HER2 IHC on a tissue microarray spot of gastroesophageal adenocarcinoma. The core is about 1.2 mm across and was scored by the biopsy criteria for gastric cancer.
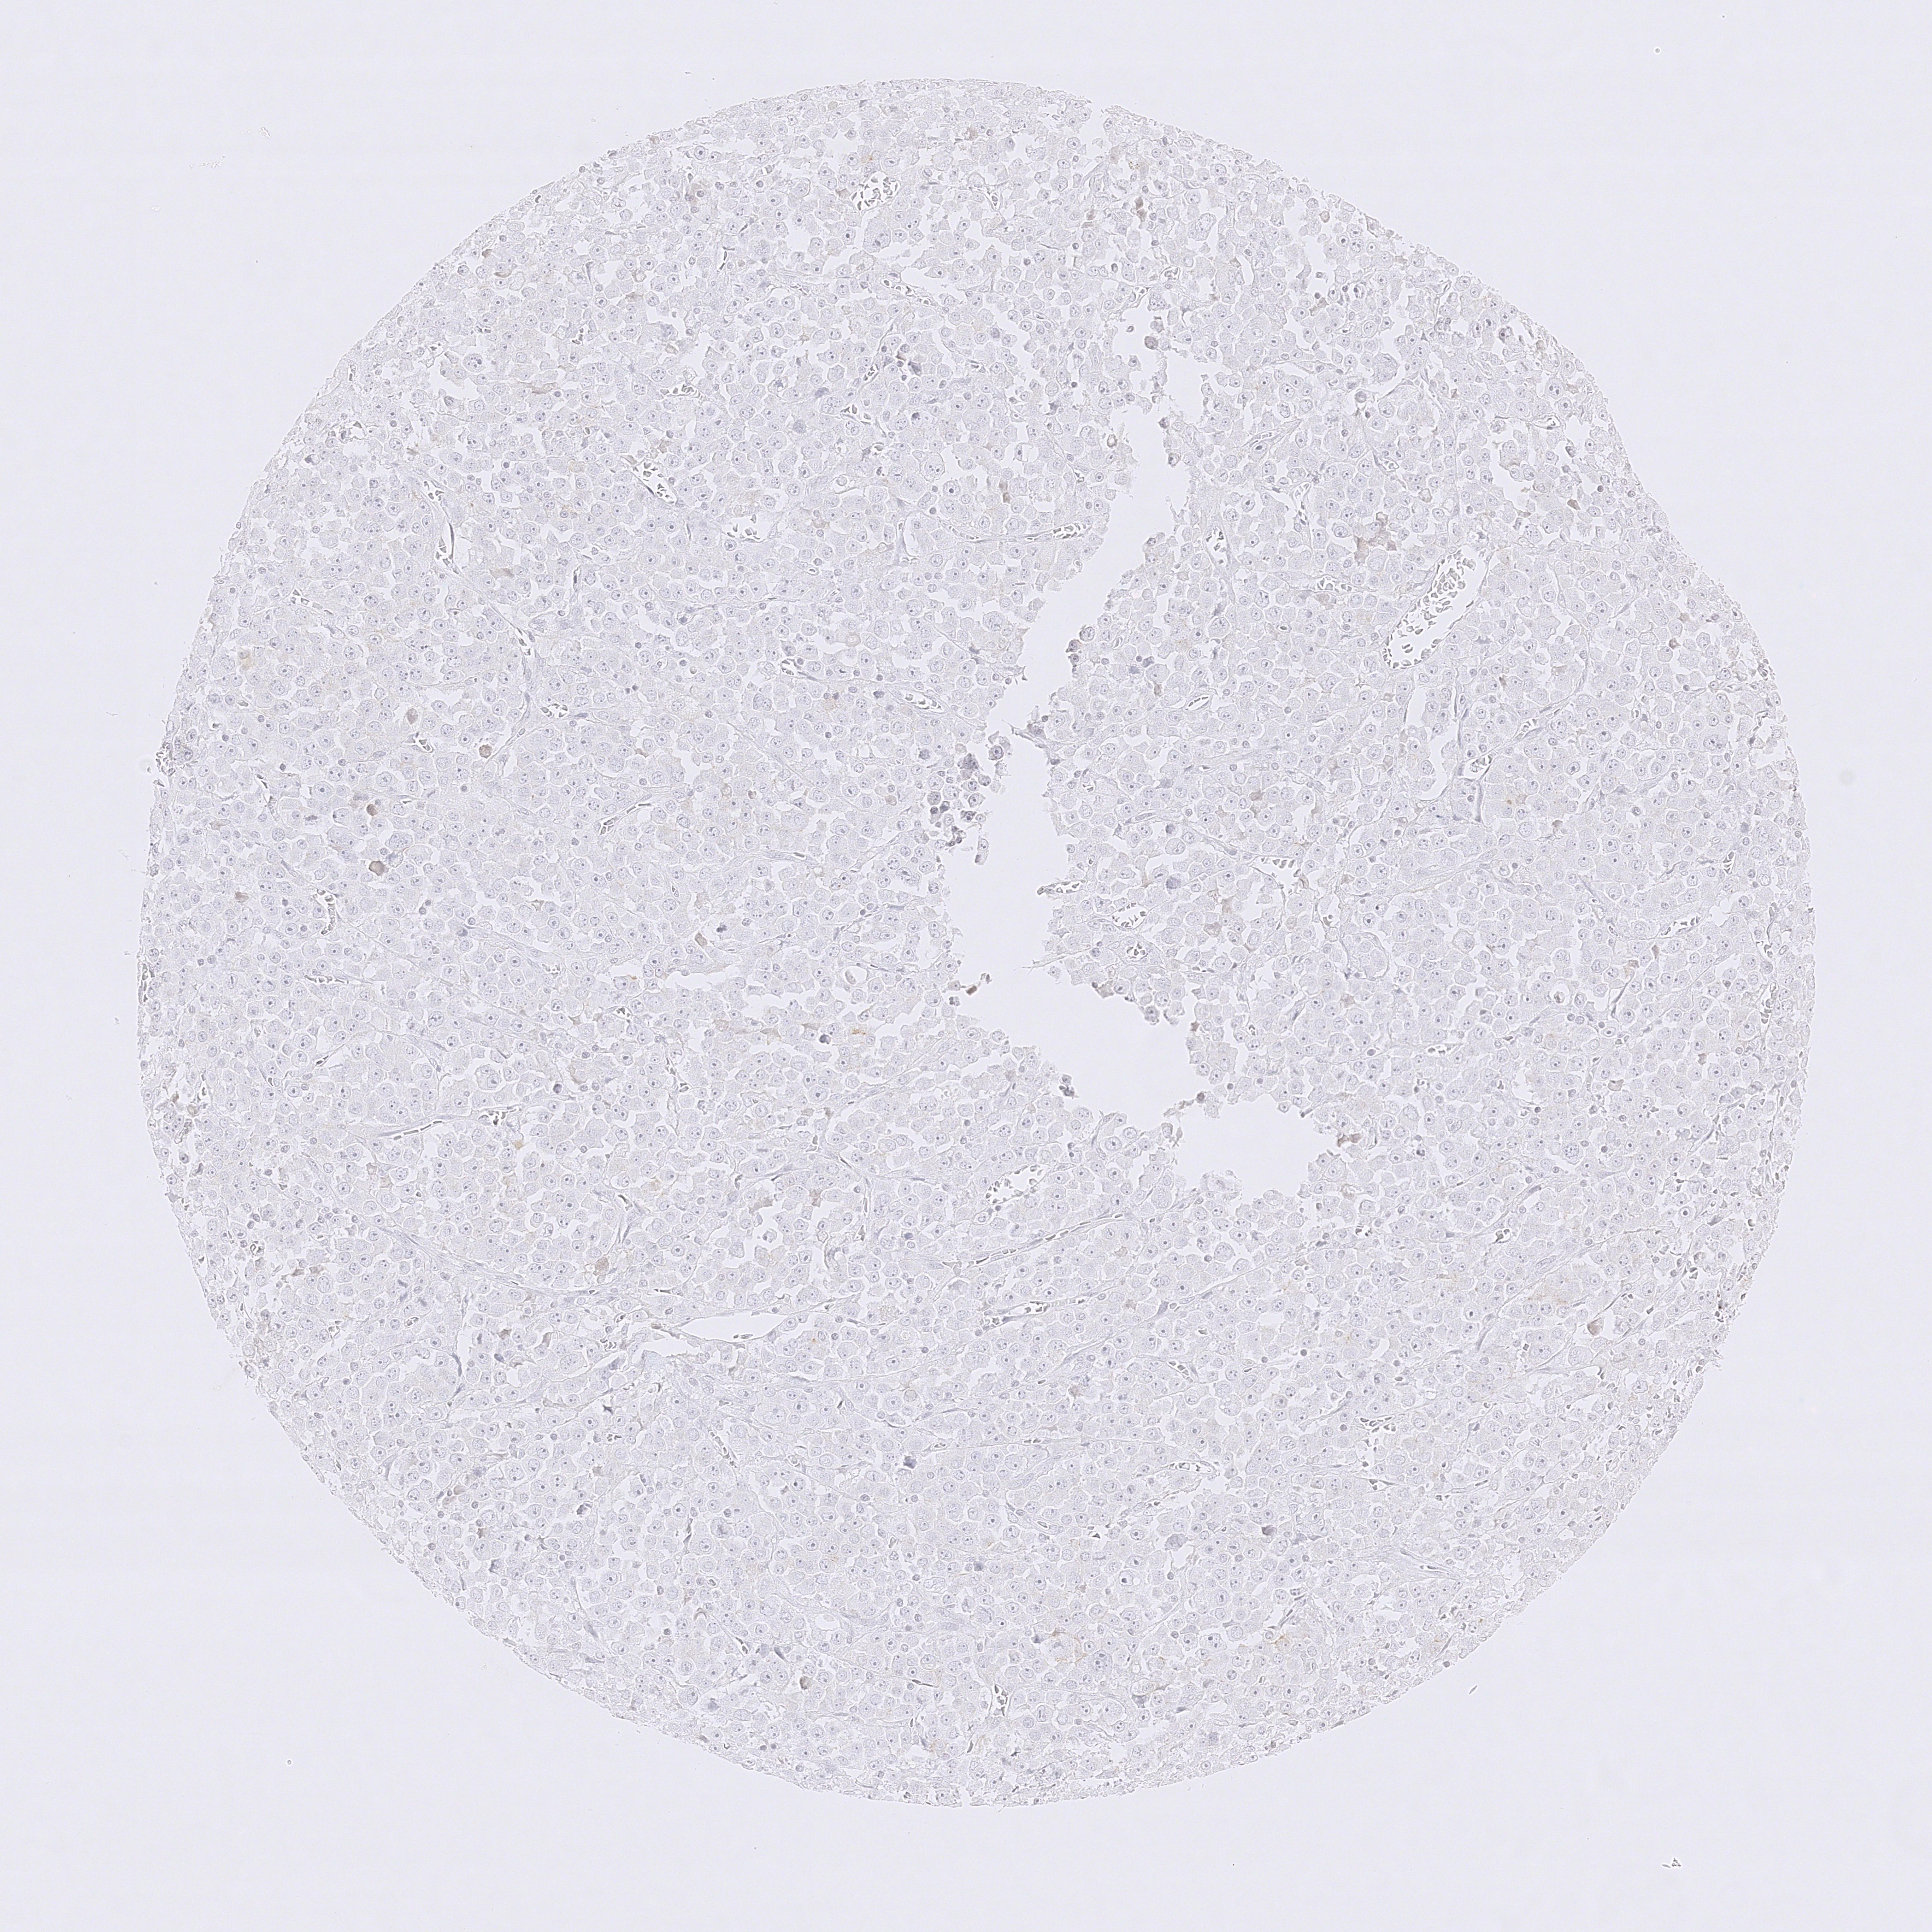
Negative for HER2 by immunohistochemistry (score 0).